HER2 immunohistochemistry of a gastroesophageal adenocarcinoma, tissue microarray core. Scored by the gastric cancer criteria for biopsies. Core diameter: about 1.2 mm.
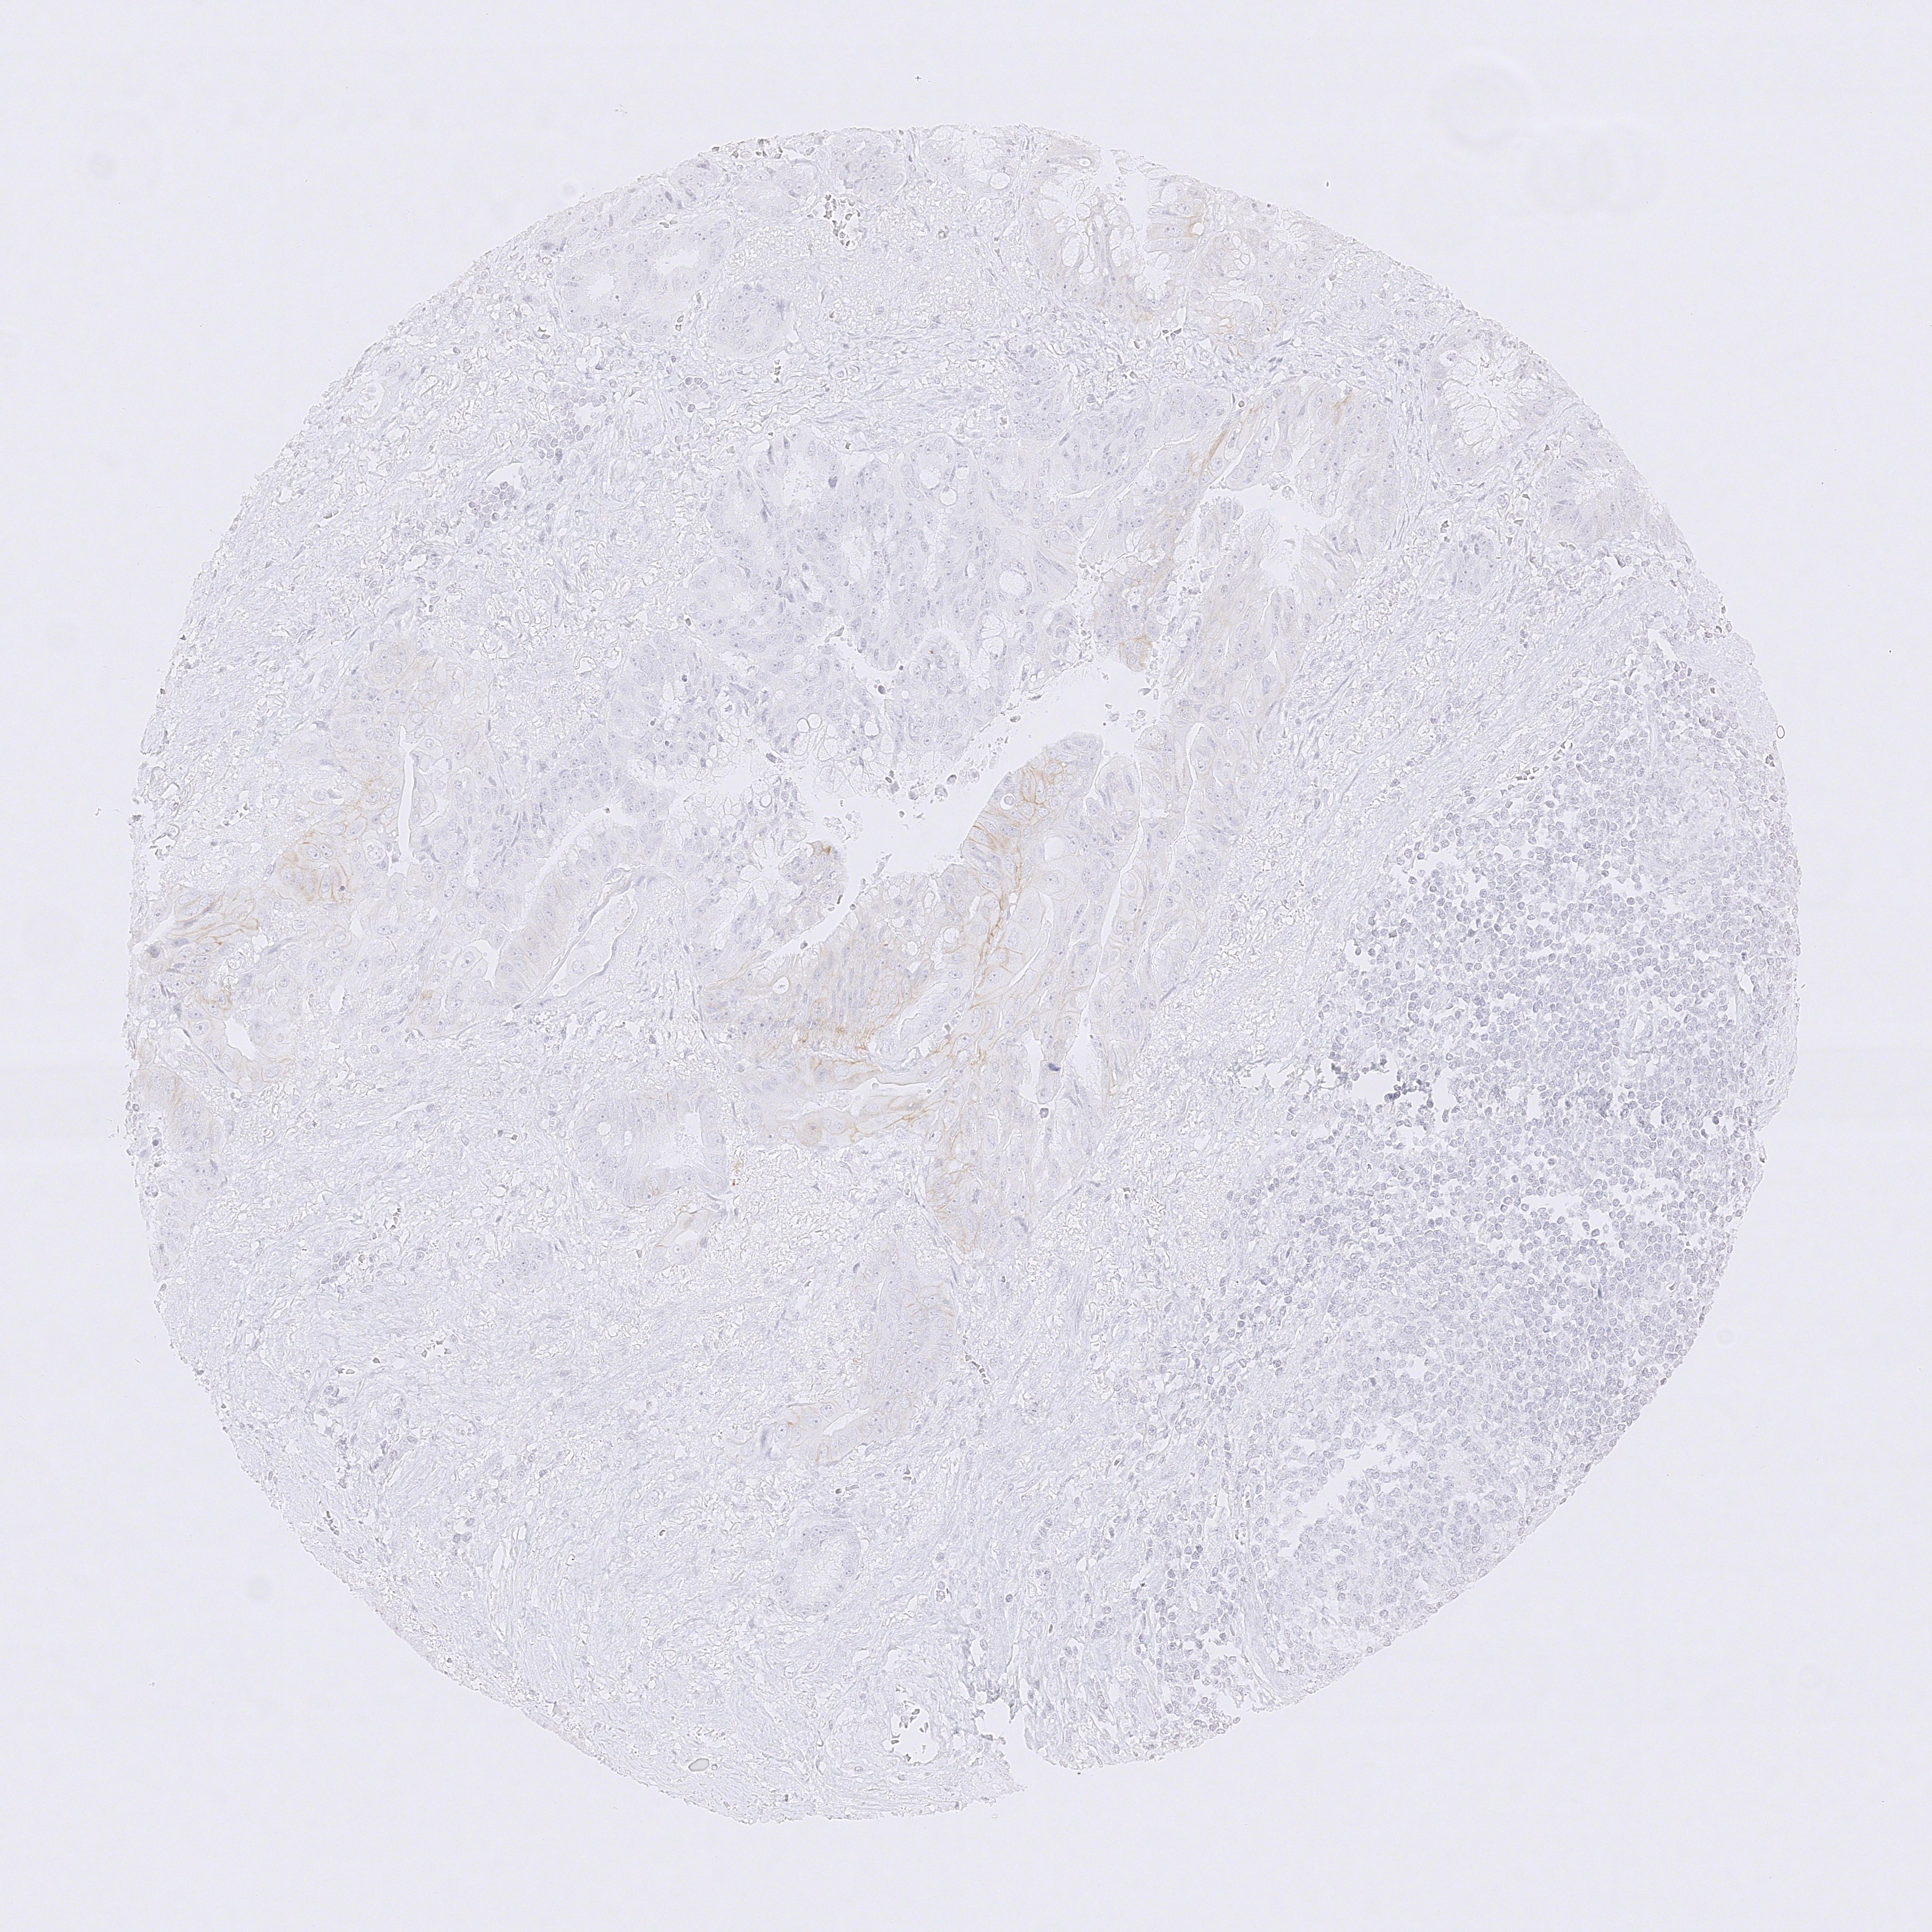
HER2 IHC score: 0
Interpretation: negative